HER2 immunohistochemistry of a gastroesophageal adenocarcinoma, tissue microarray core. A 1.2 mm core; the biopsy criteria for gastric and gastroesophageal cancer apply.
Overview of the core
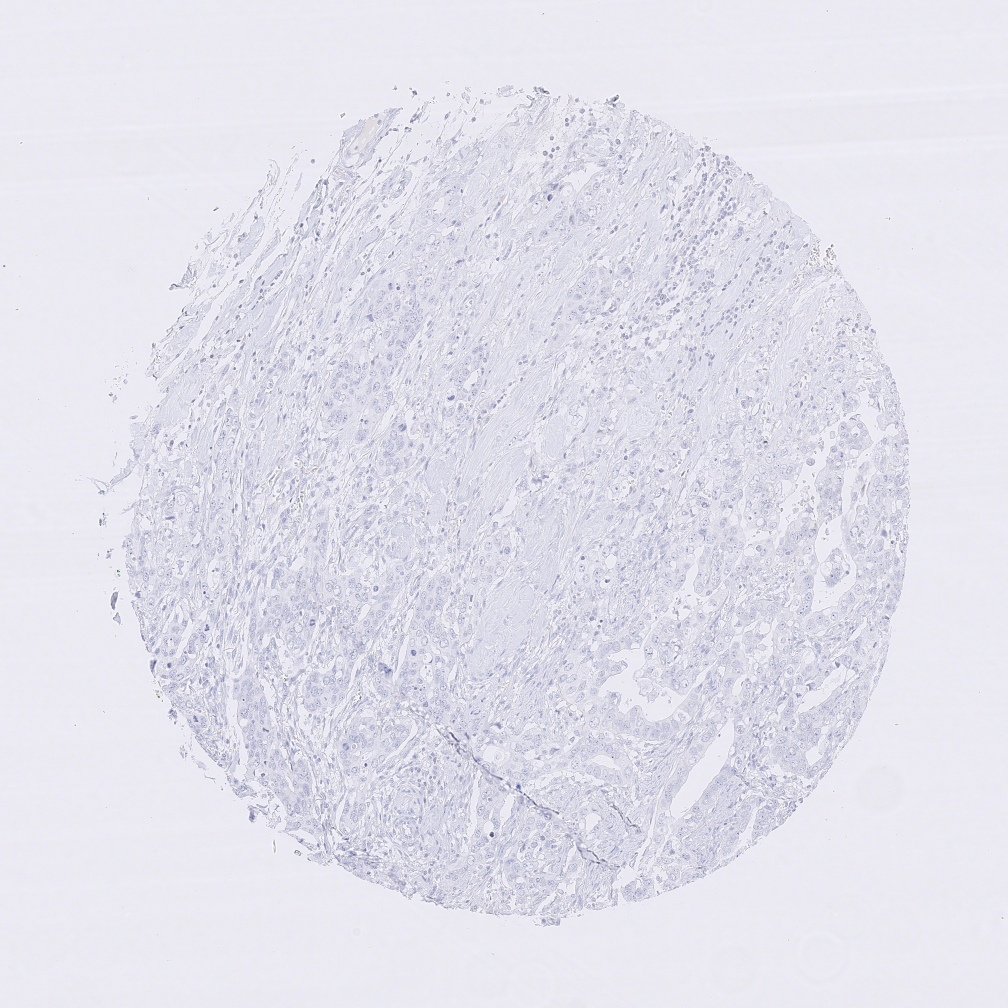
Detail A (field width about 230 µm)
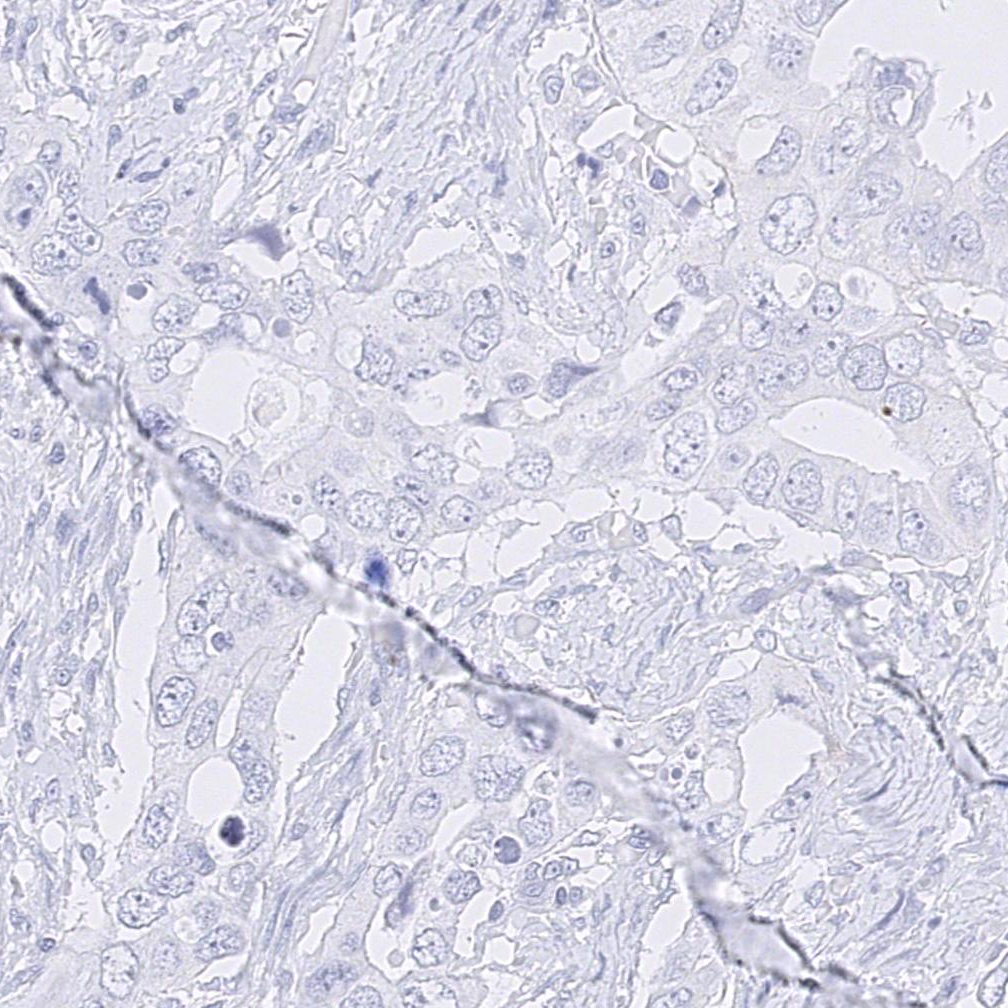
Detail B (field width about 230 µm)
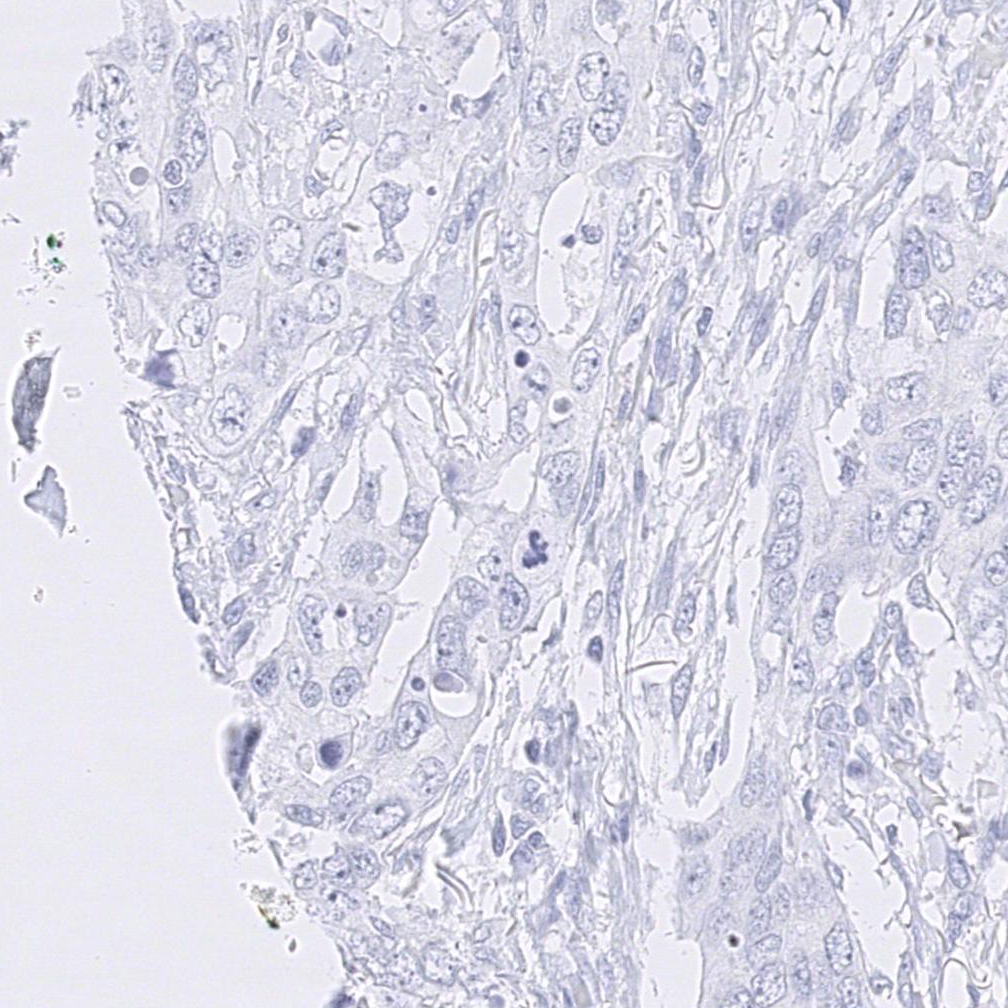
Score 0, which is negative.